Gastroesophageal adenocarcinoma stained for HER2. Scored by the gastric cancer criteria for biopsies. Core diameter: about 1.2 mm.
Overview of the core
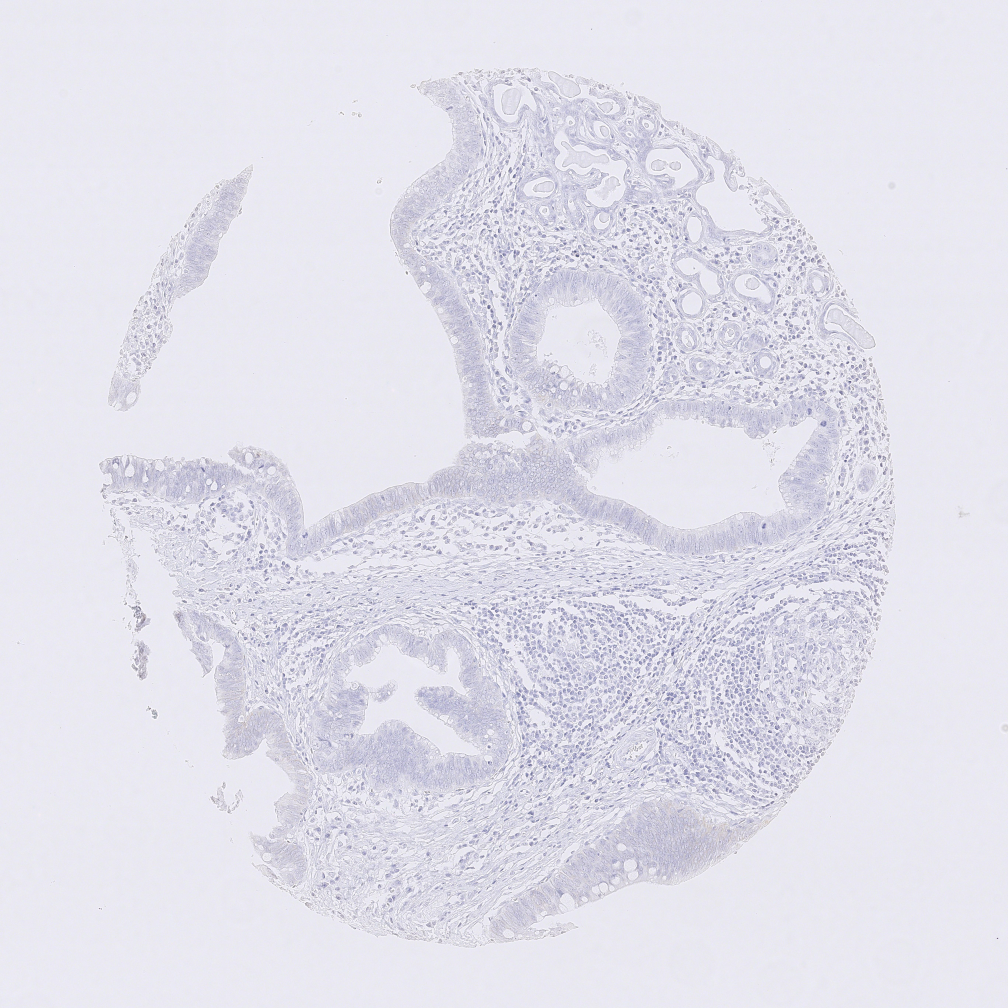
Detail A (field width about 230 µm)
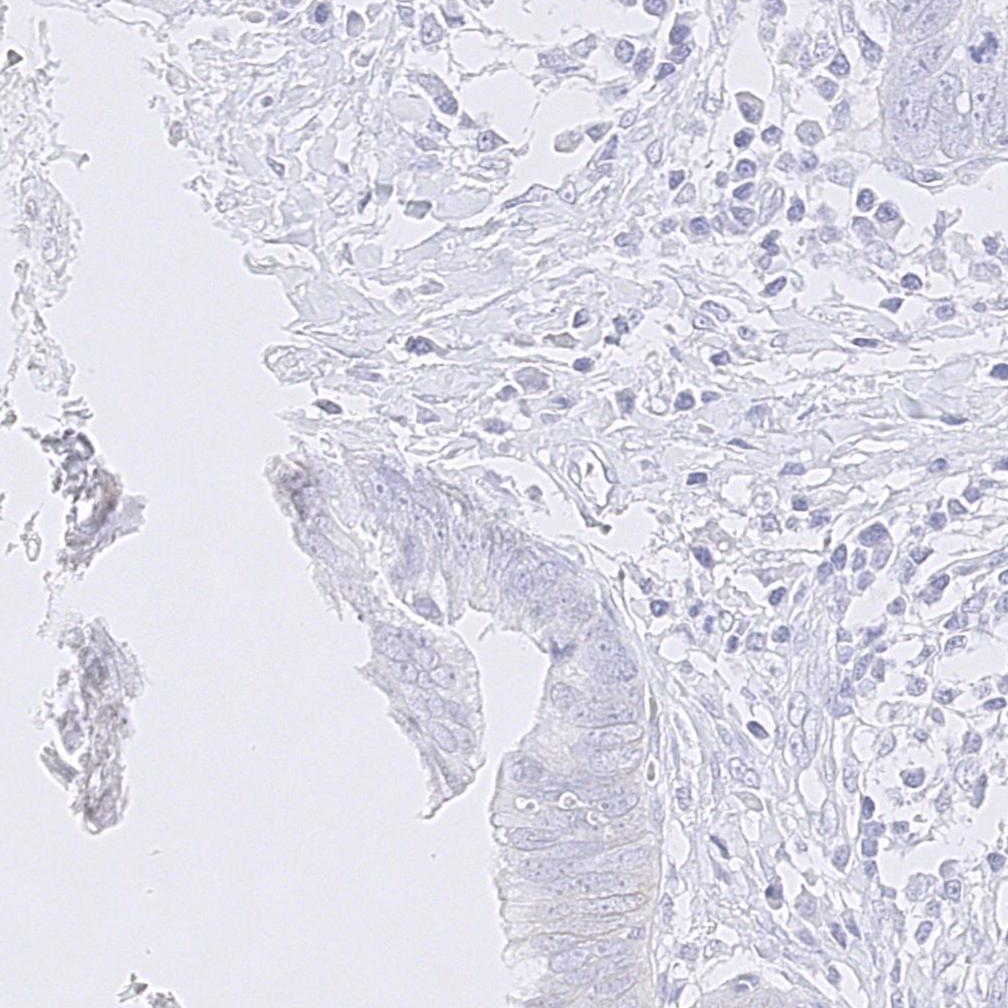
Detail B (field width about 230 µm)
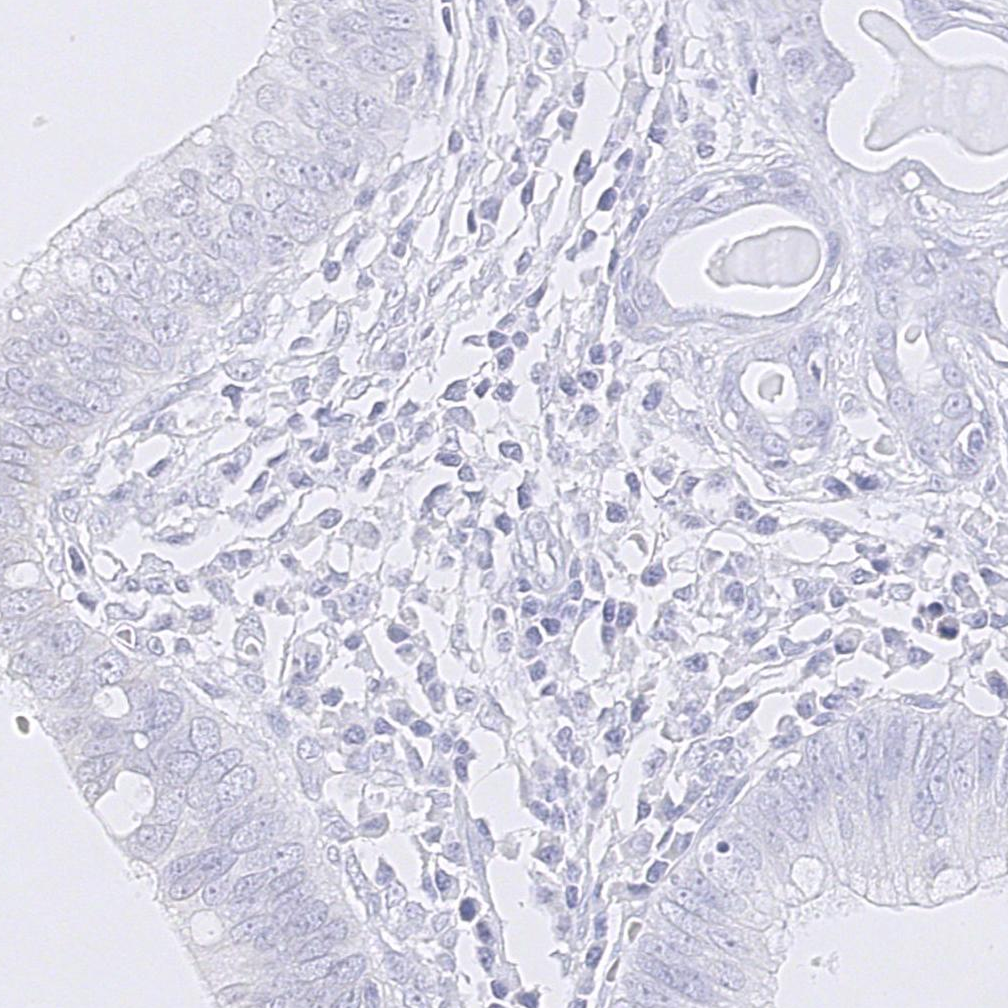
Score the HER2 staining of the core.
IHC score 0, defined as no group of 5 or more tumor cells with membrane staining. The result is negative.